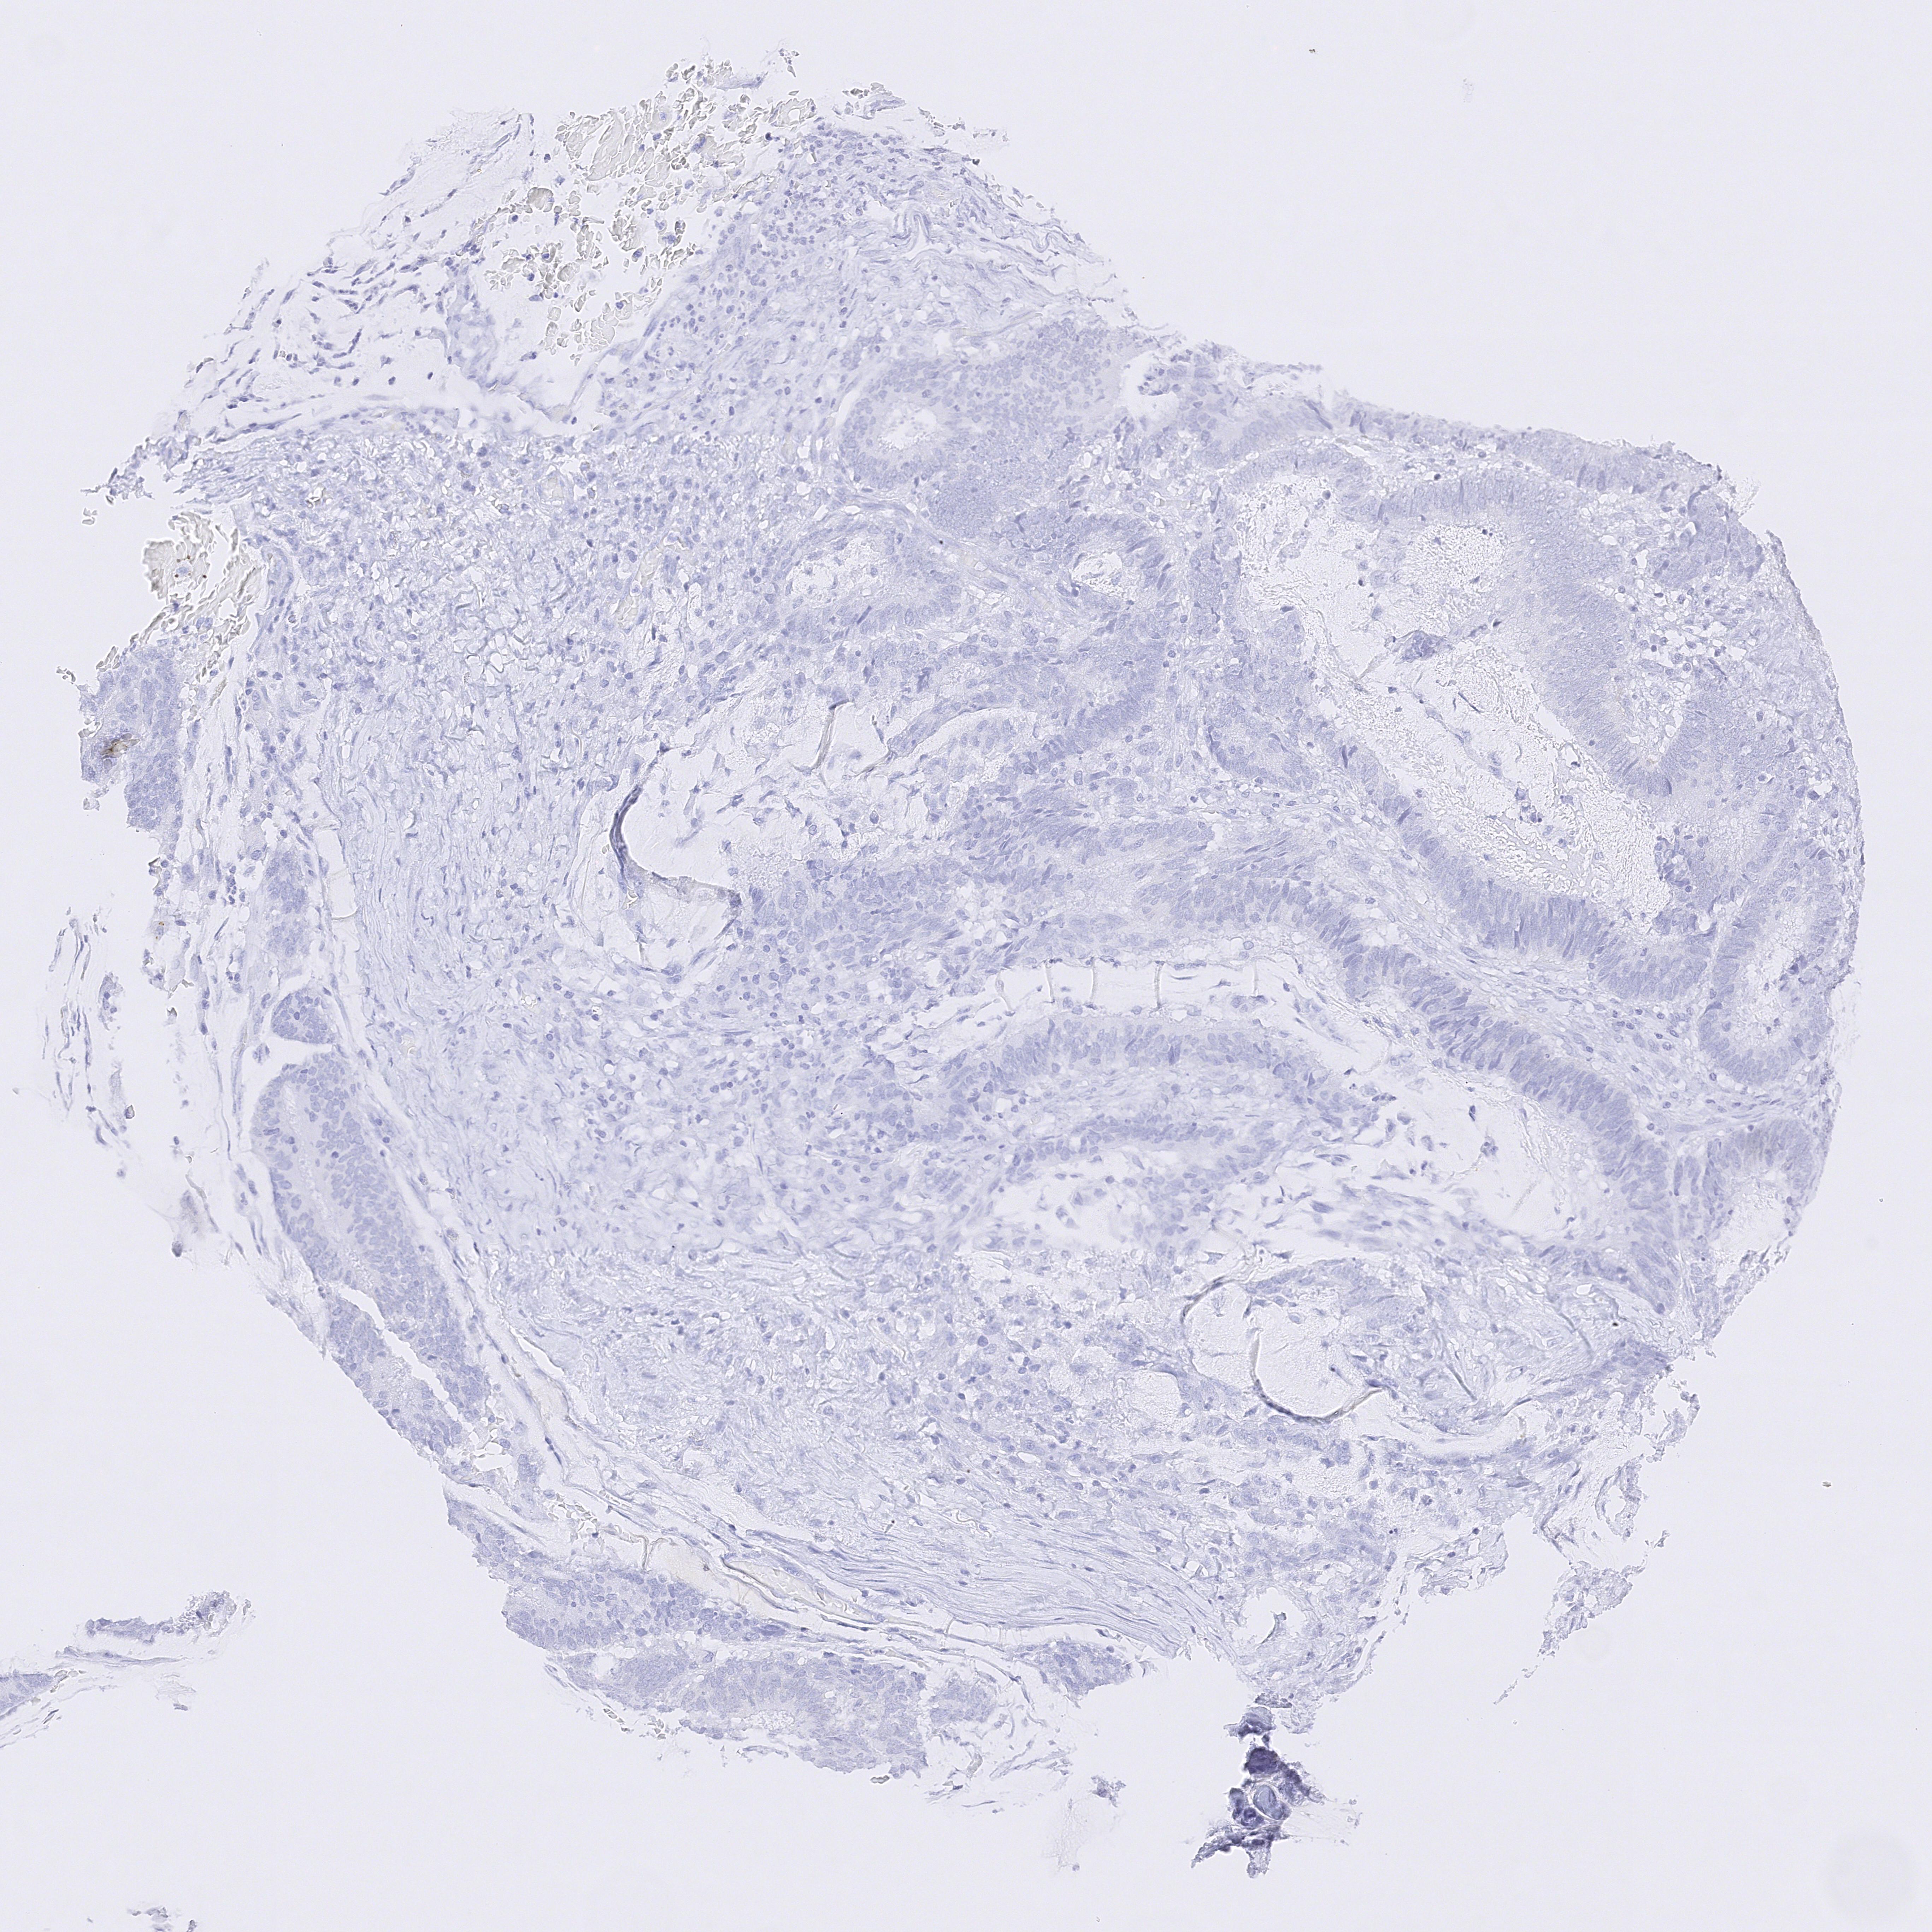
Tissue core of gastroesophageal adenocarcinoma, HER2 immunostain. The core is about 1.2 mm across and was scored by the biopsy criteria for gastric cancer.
HER2 score: 0, negative. This score means no group of 5 or more tumor cells with membrane staining.